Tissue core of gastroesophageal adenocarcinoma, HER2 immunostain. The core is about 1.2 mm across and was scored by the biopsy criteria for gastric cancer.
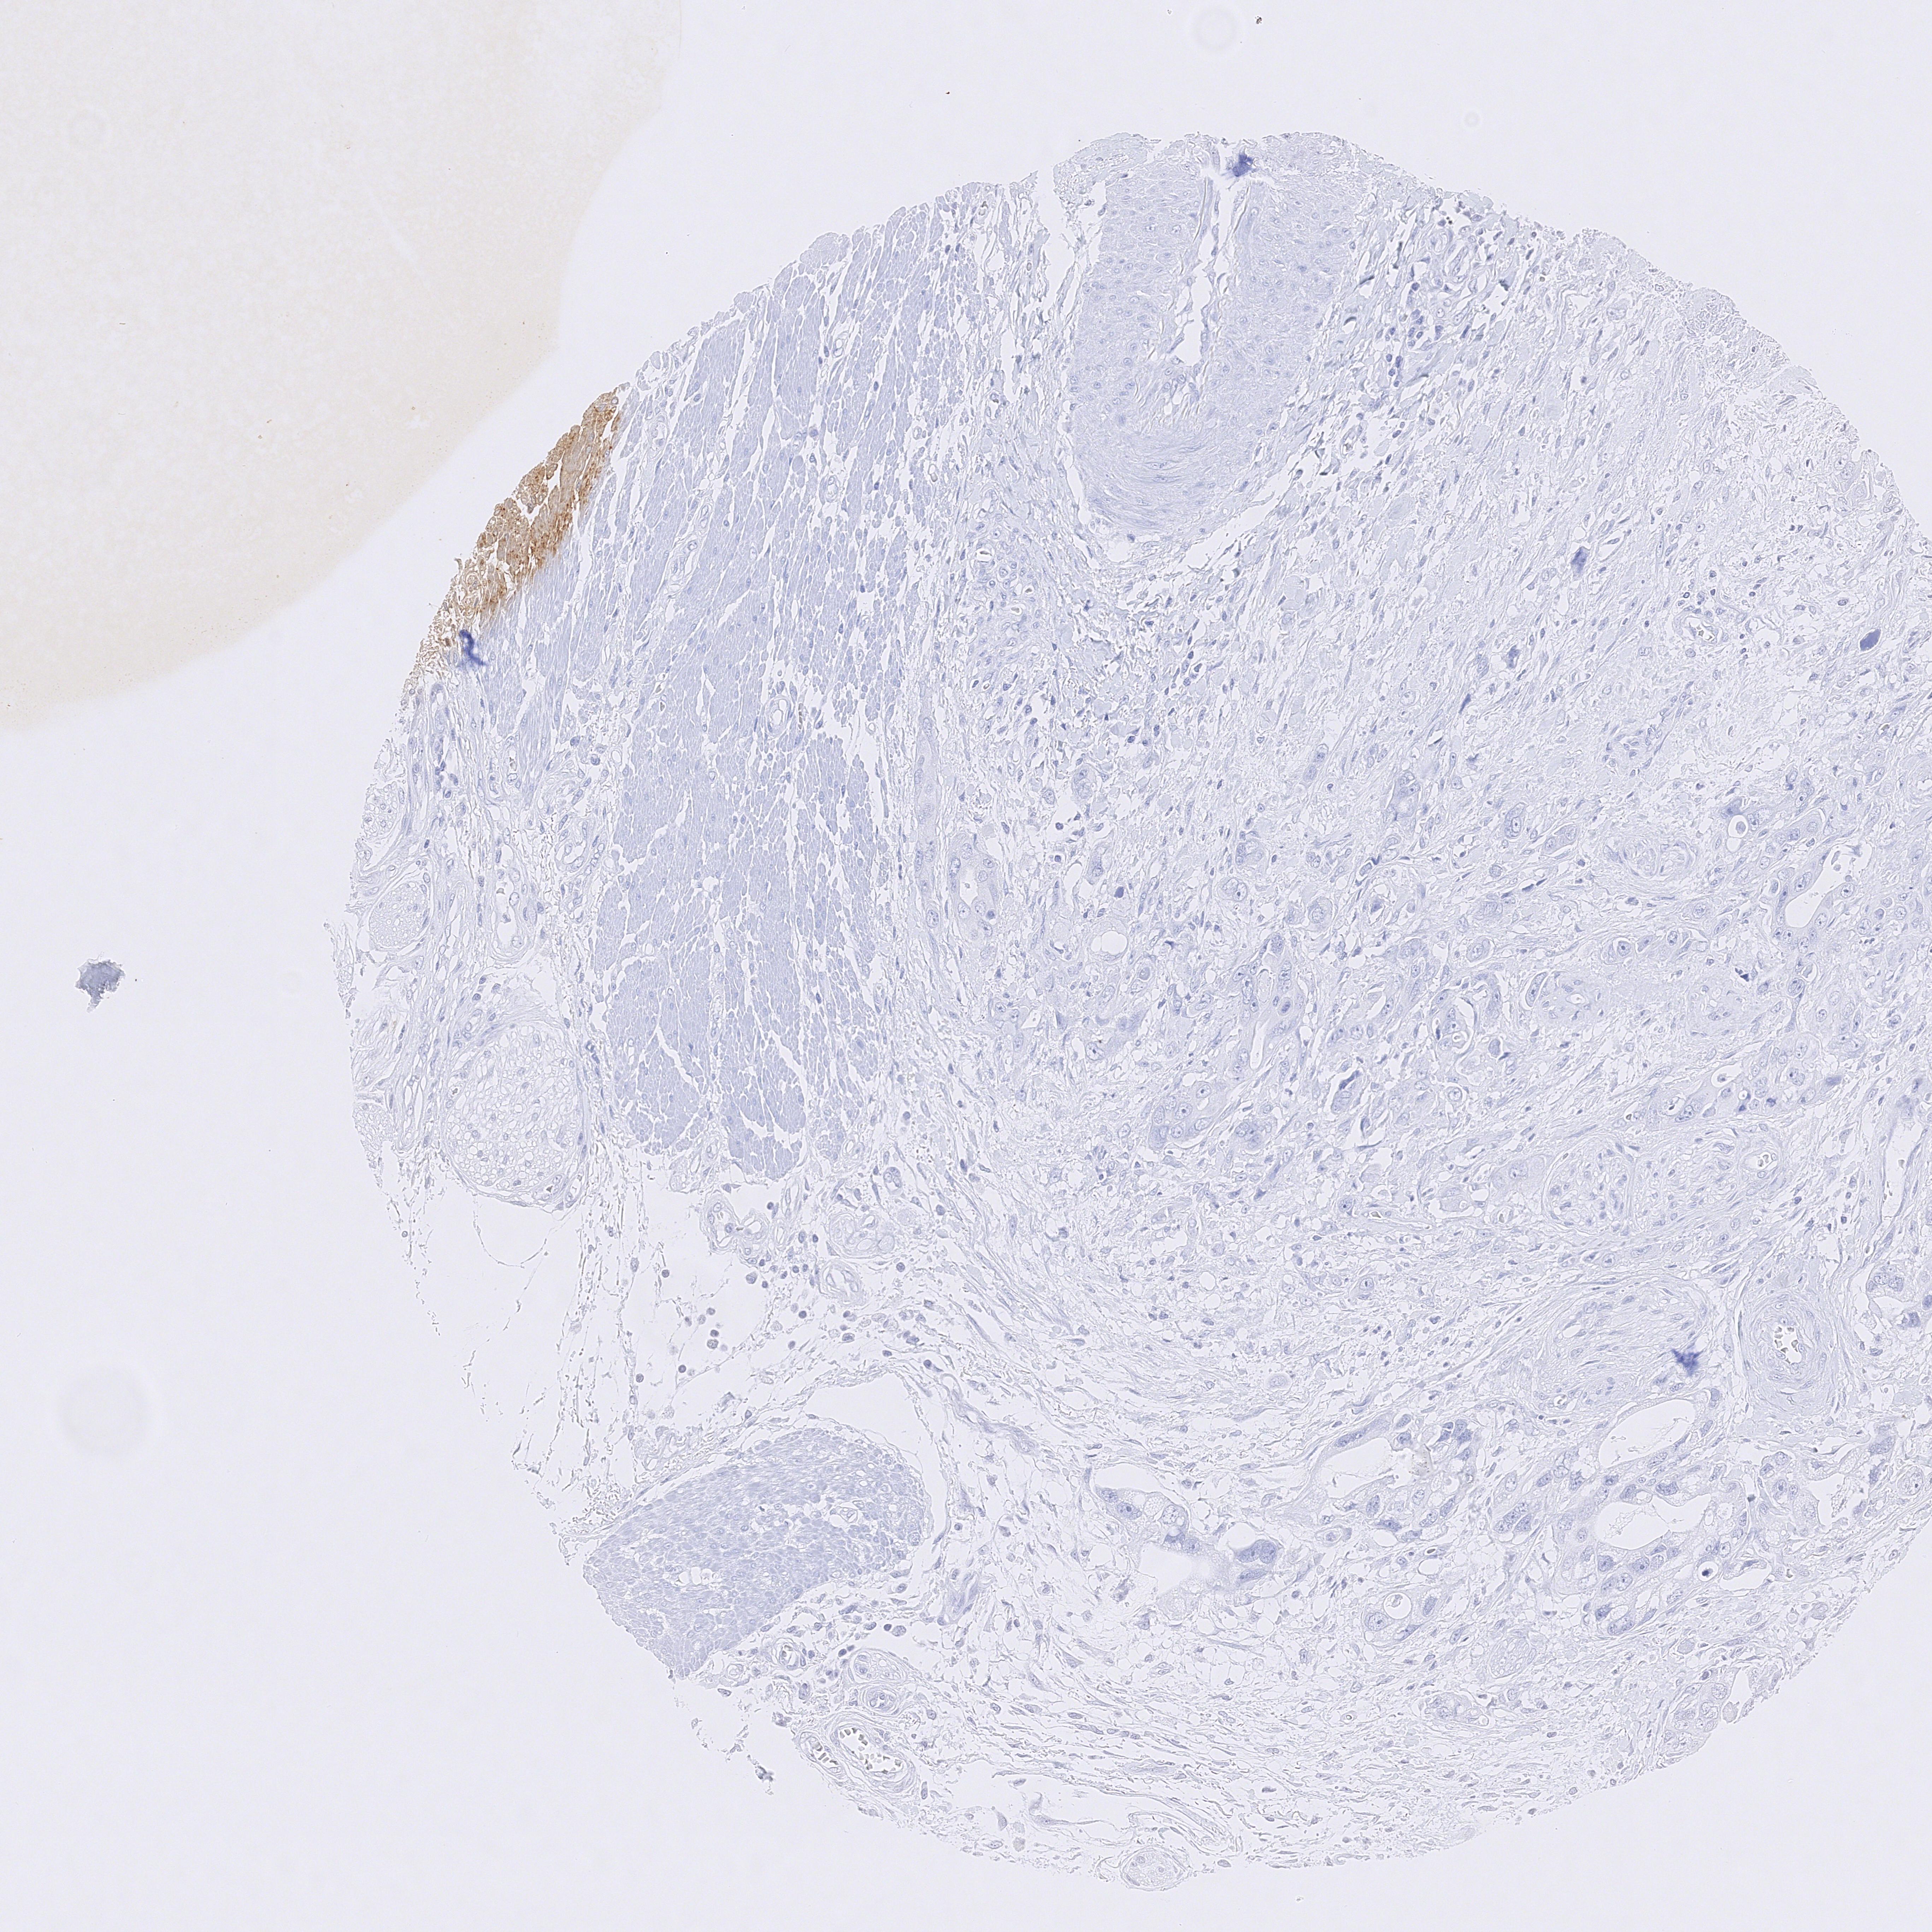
HER2 score: 0
Interpretation: negative